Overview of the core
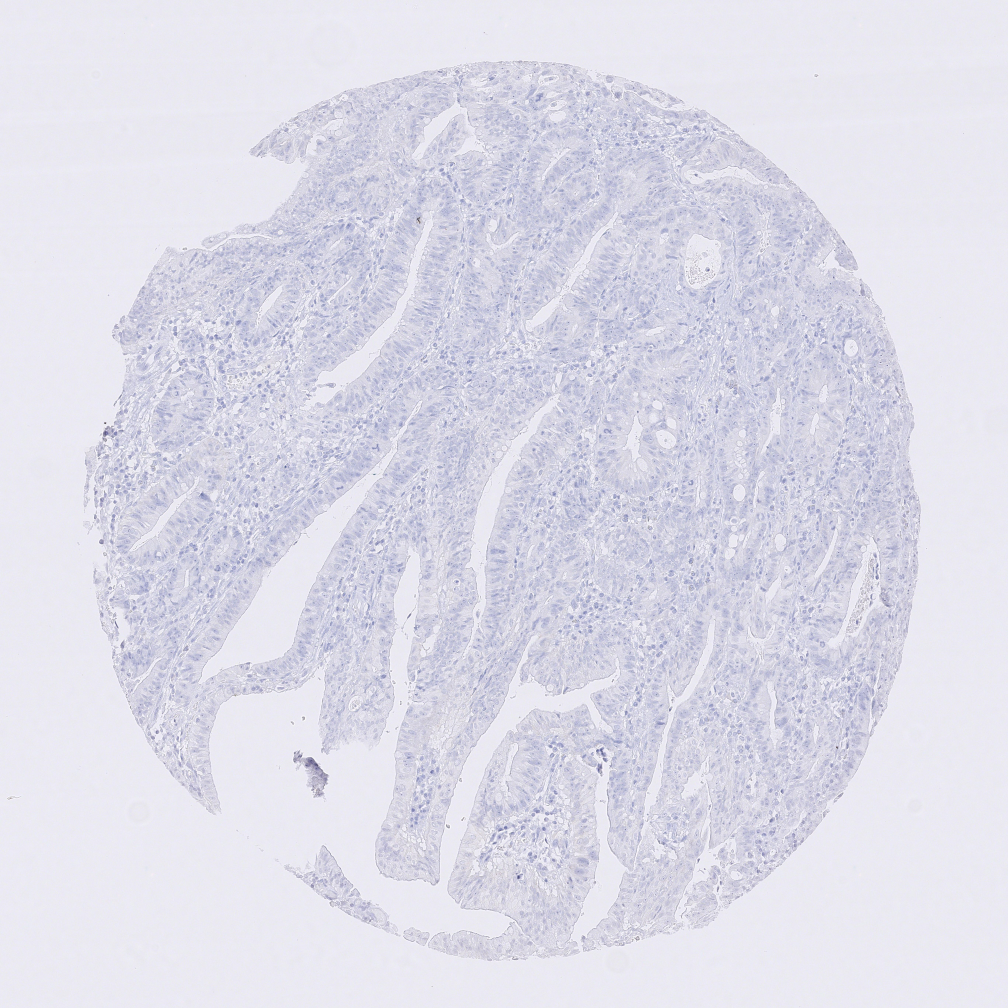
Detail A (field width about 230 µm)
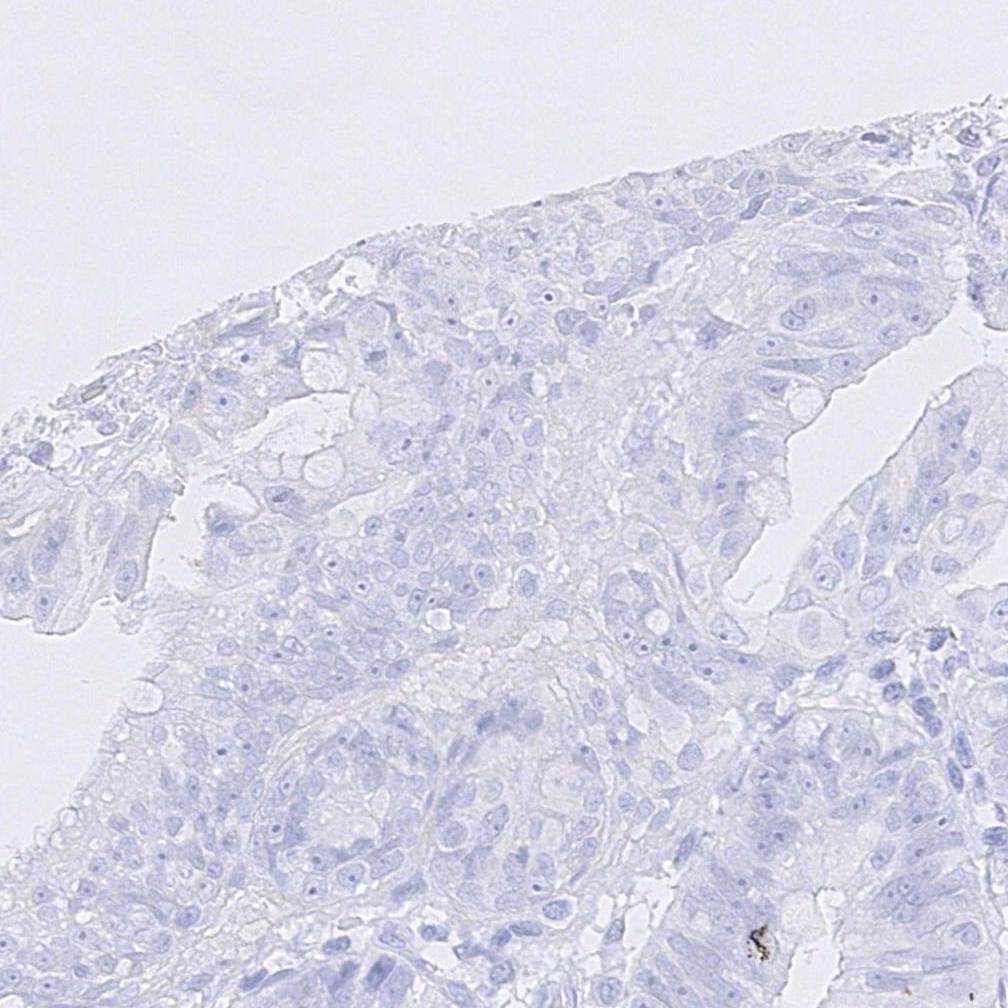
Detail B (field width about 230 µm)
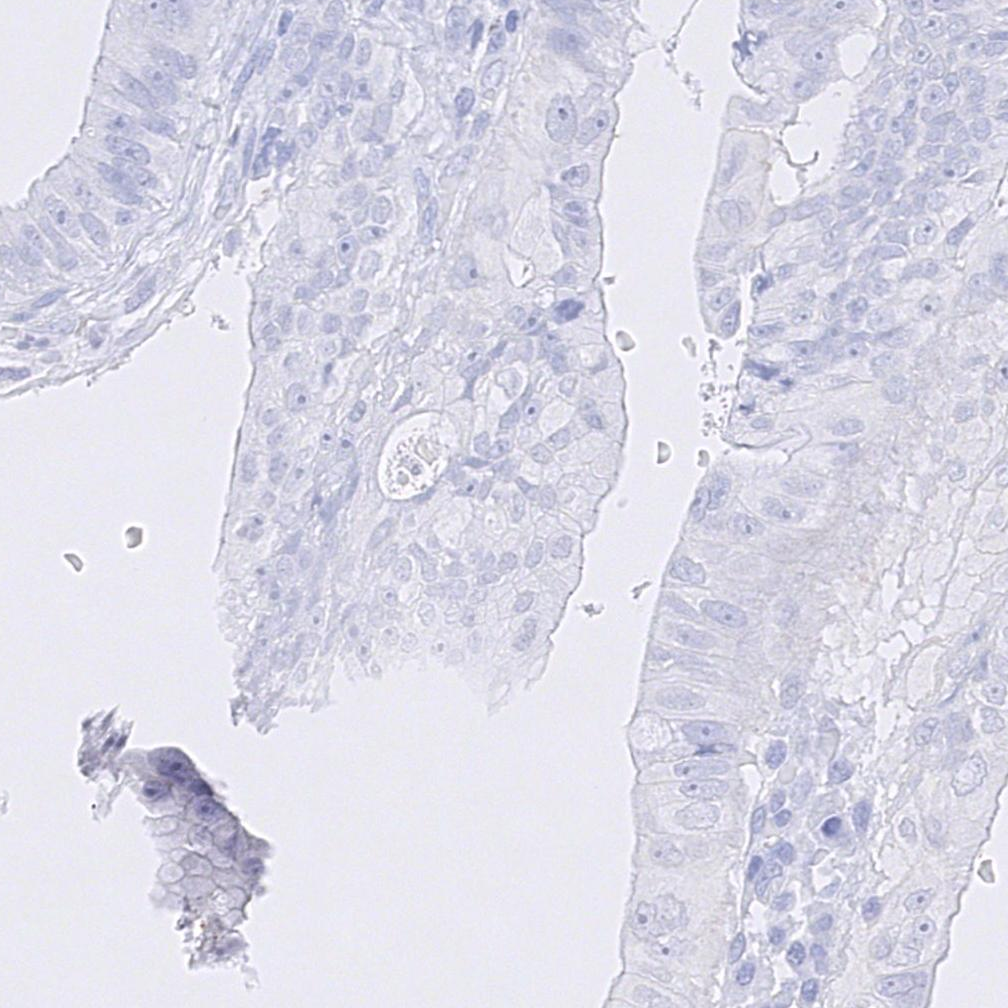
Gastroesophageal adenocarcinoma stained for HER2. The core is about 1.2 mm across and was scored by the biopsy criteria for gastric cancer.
{"her2_score": "0", "interpretation": "negative"}